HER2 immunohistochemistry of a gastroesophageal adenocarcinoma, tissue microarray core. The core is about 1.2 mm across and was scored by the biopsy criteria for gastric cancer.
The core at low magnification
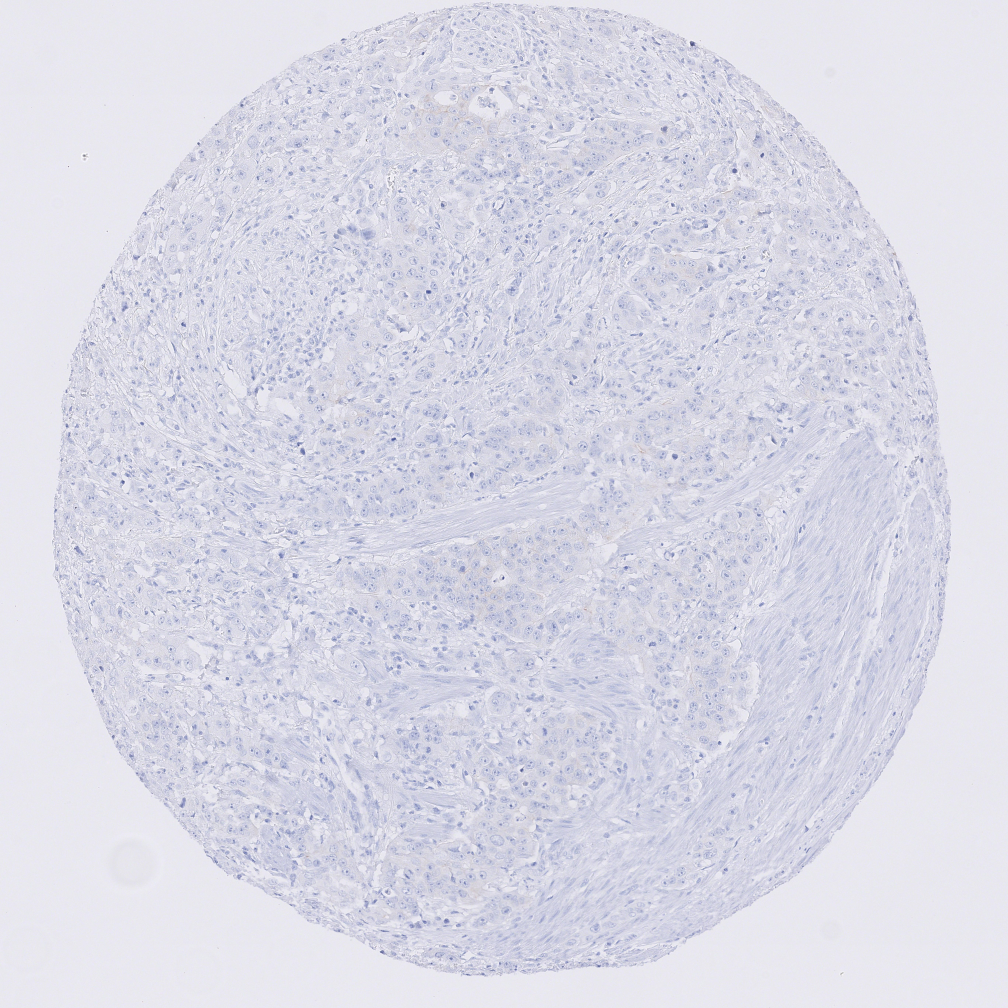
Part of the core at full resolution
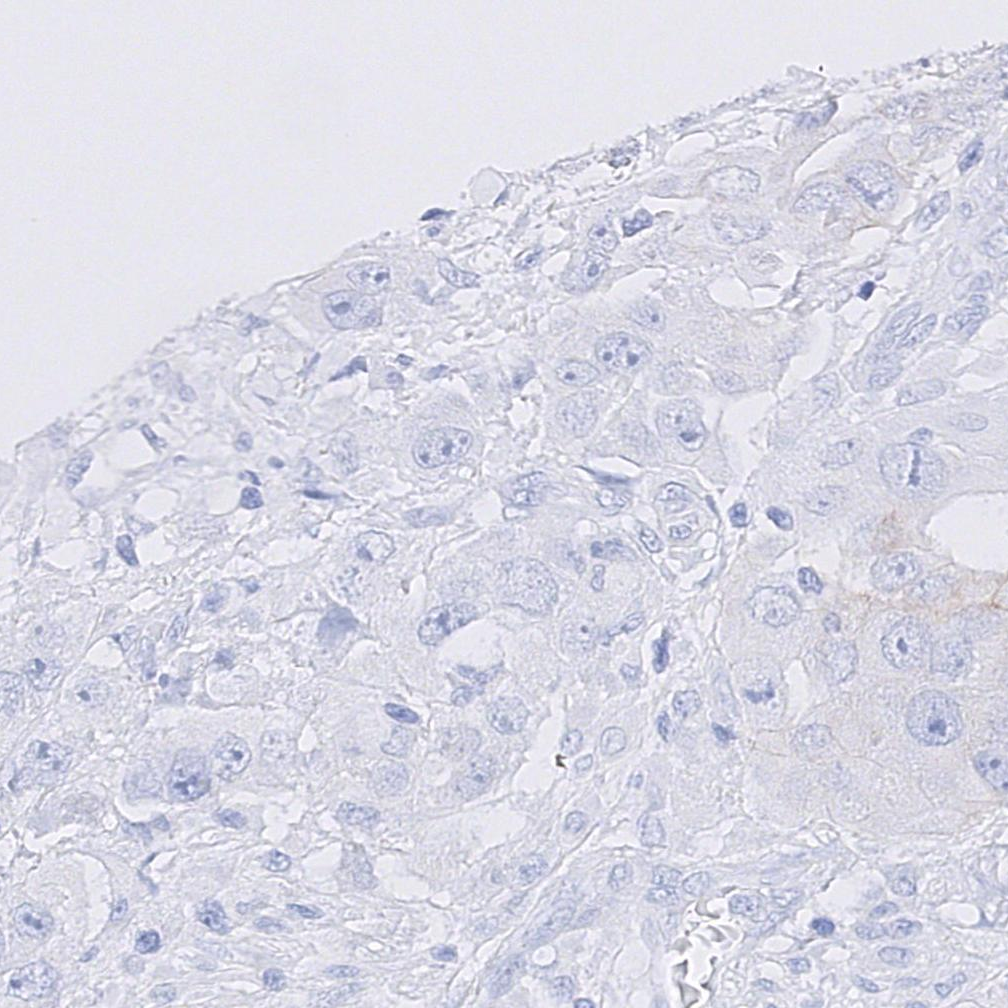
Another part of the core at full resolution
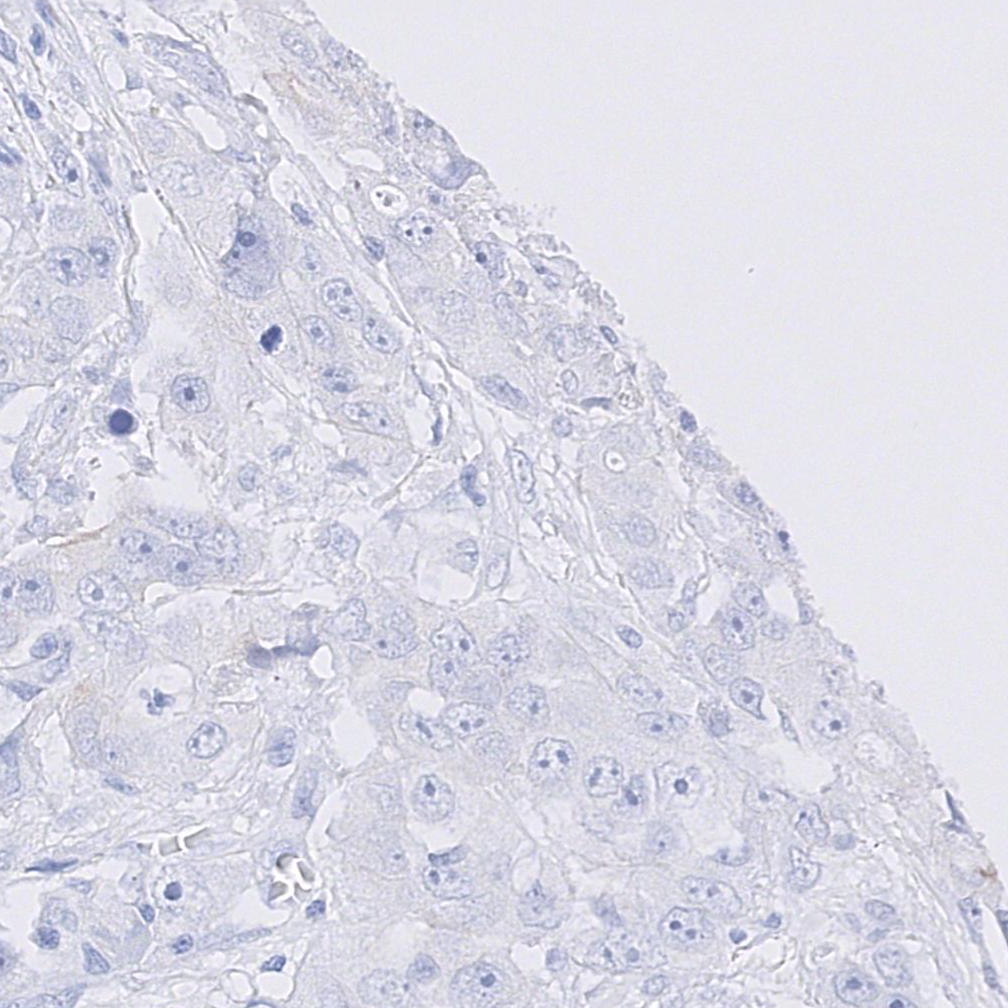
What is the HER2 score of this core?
HER2 IHC score 0, defined as no membrane staining, or staining in fewer than 5 tumor cells. The result is negative.